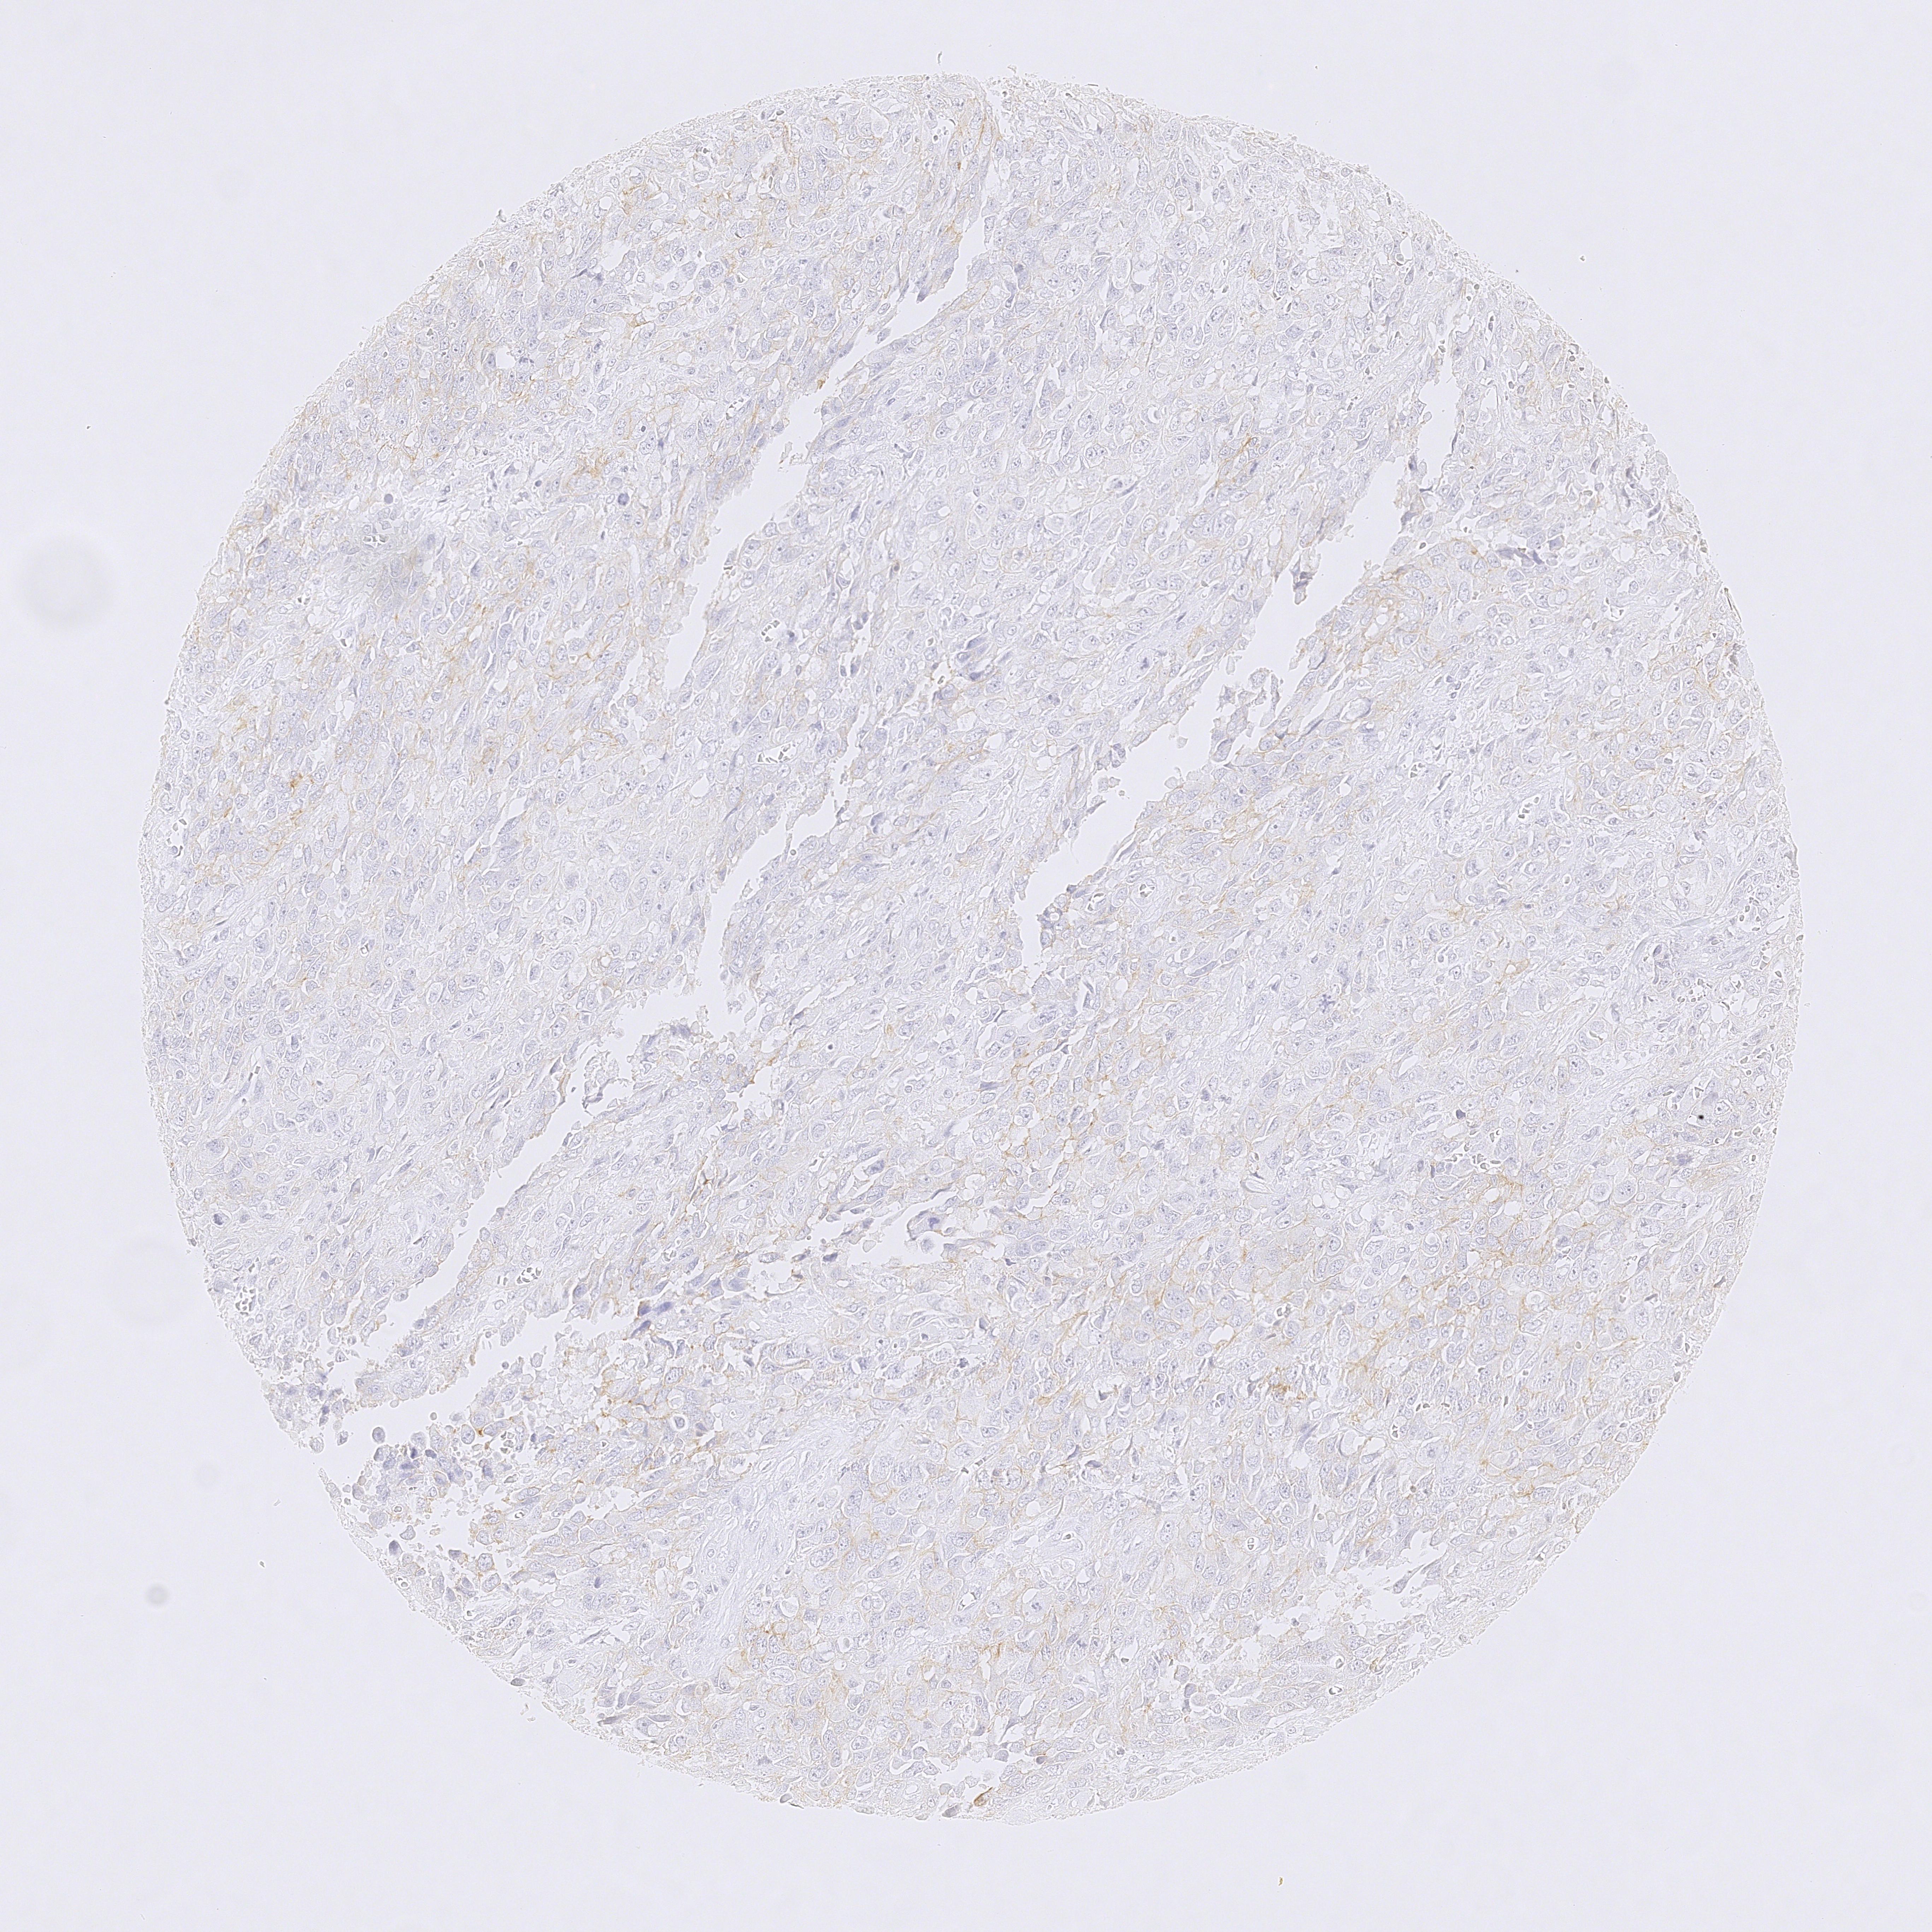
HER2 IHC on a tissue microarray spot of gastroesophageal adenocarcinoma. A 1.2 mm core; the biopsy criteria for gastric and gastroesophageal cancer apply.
IHC score: 0
Interpretation: negative